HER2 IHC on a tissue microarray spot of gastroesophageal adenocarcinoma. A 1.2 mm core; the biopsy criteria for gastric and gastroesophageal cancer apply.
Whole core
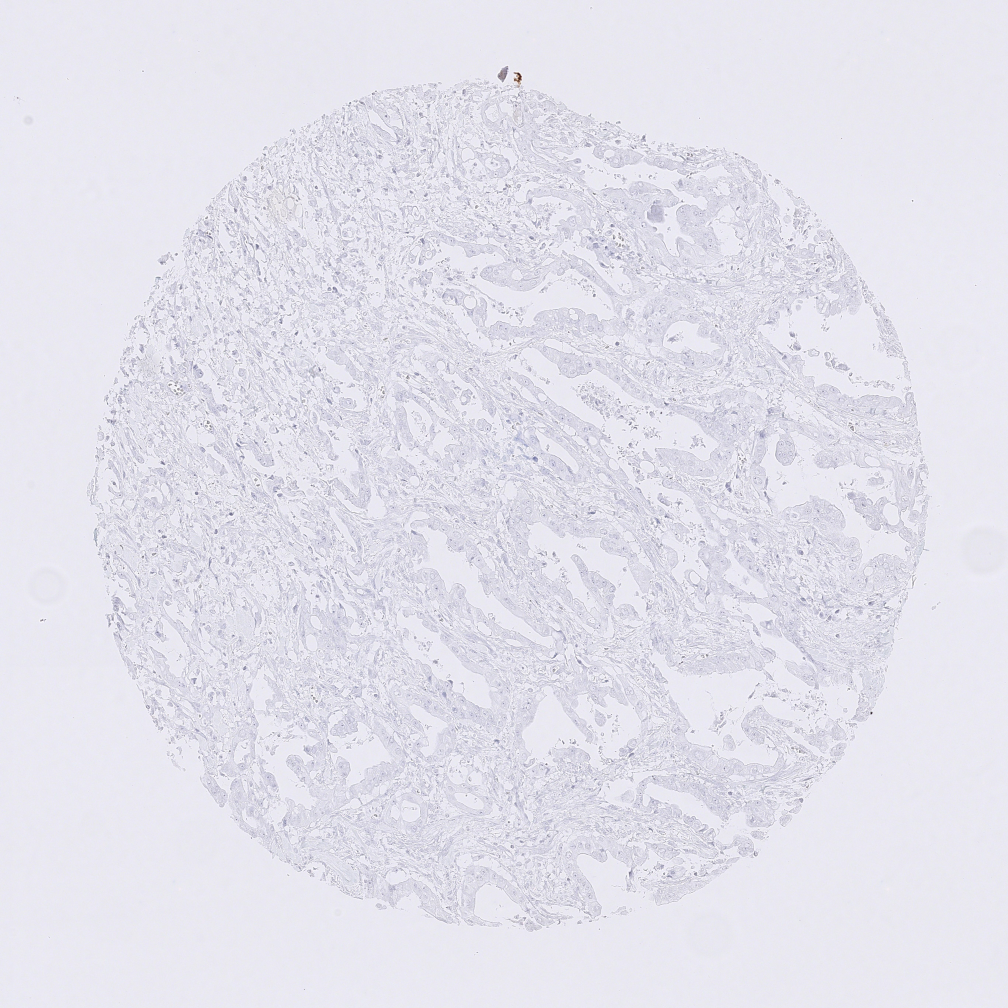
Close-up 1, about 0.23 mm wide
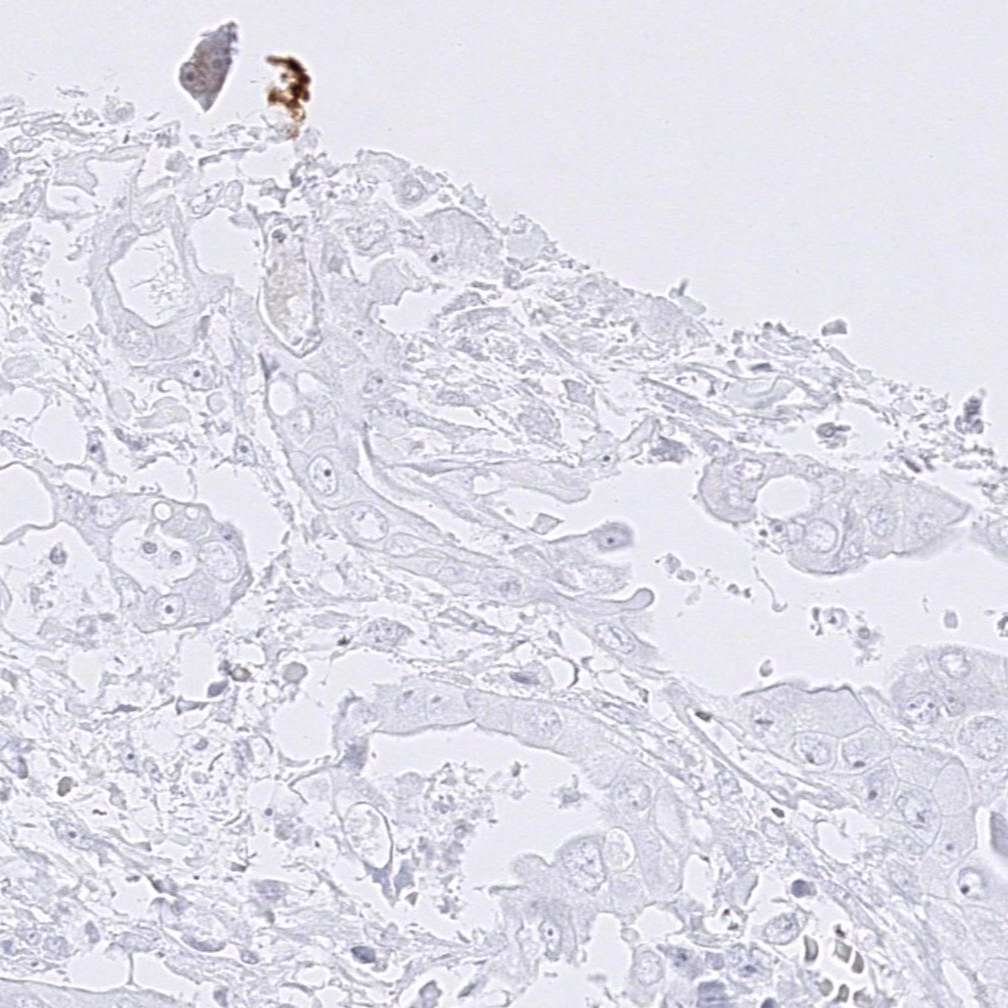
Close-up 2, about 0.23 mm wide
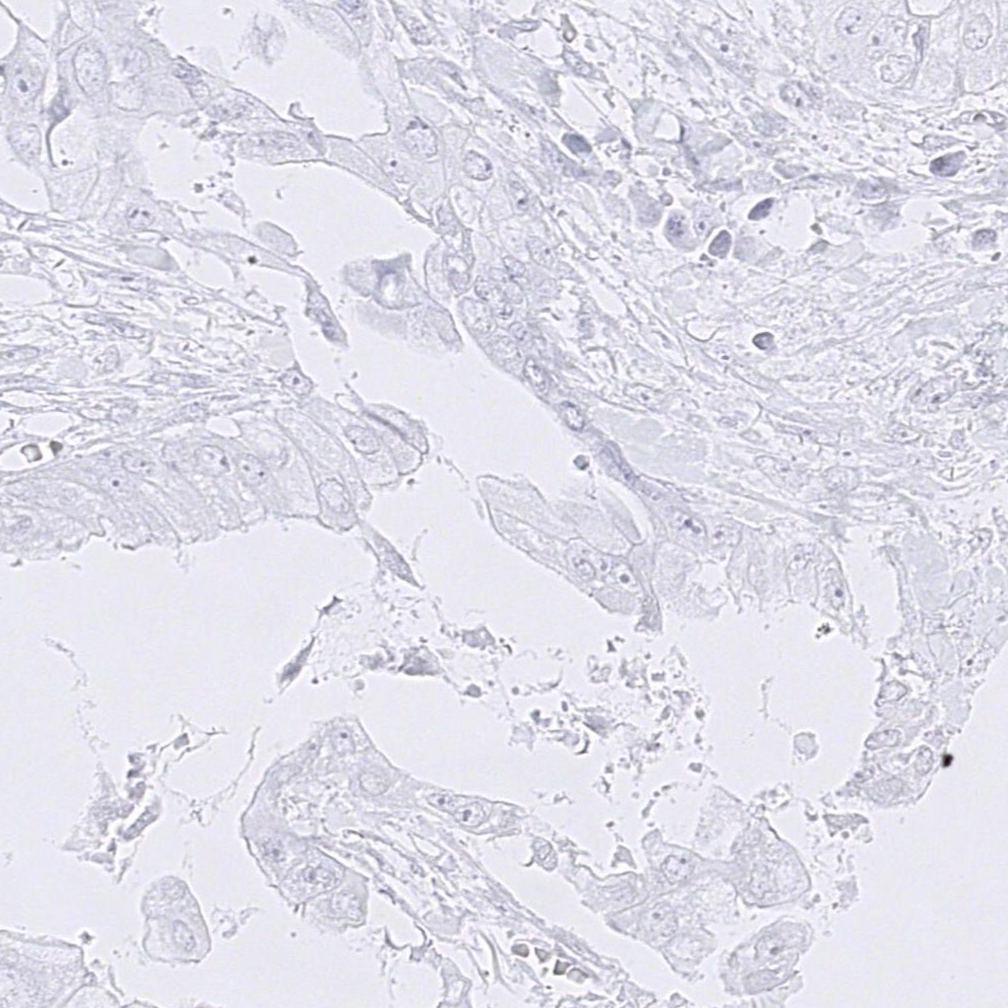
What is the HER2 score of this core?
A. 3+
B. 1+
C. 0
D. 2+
C. 0